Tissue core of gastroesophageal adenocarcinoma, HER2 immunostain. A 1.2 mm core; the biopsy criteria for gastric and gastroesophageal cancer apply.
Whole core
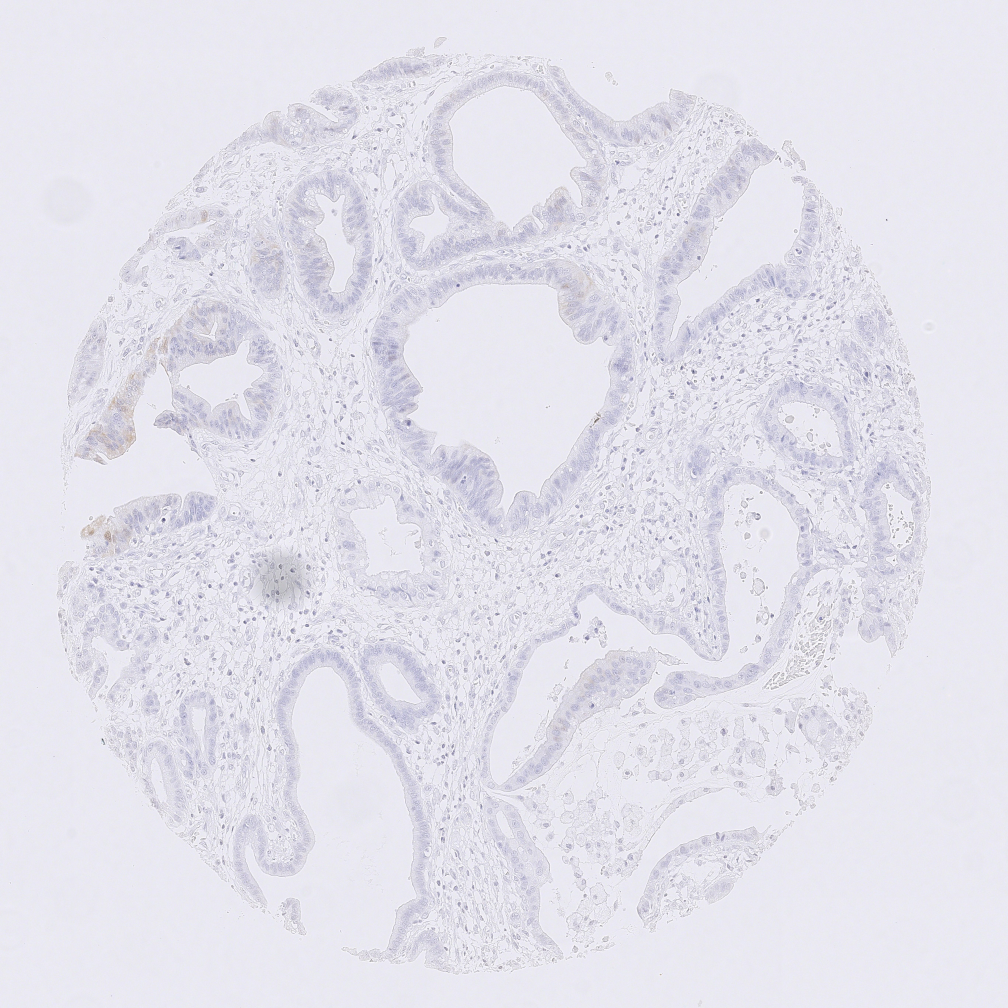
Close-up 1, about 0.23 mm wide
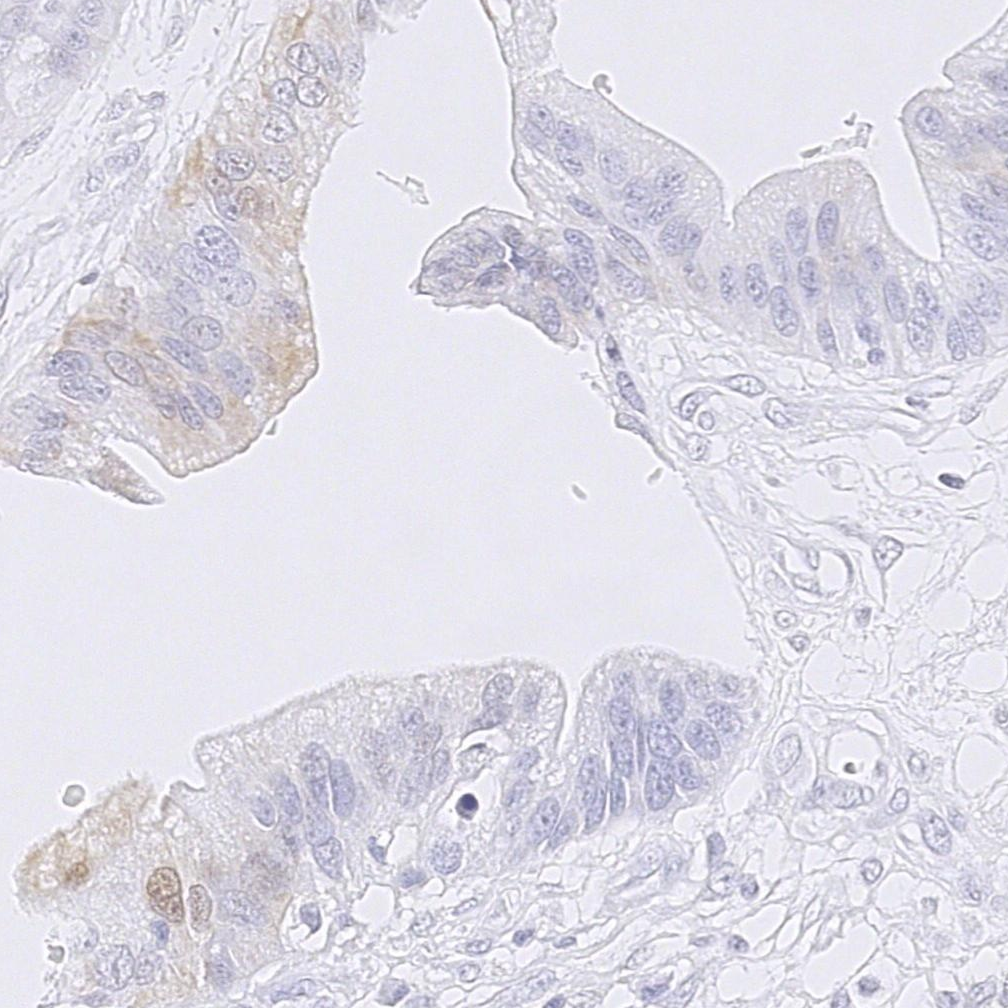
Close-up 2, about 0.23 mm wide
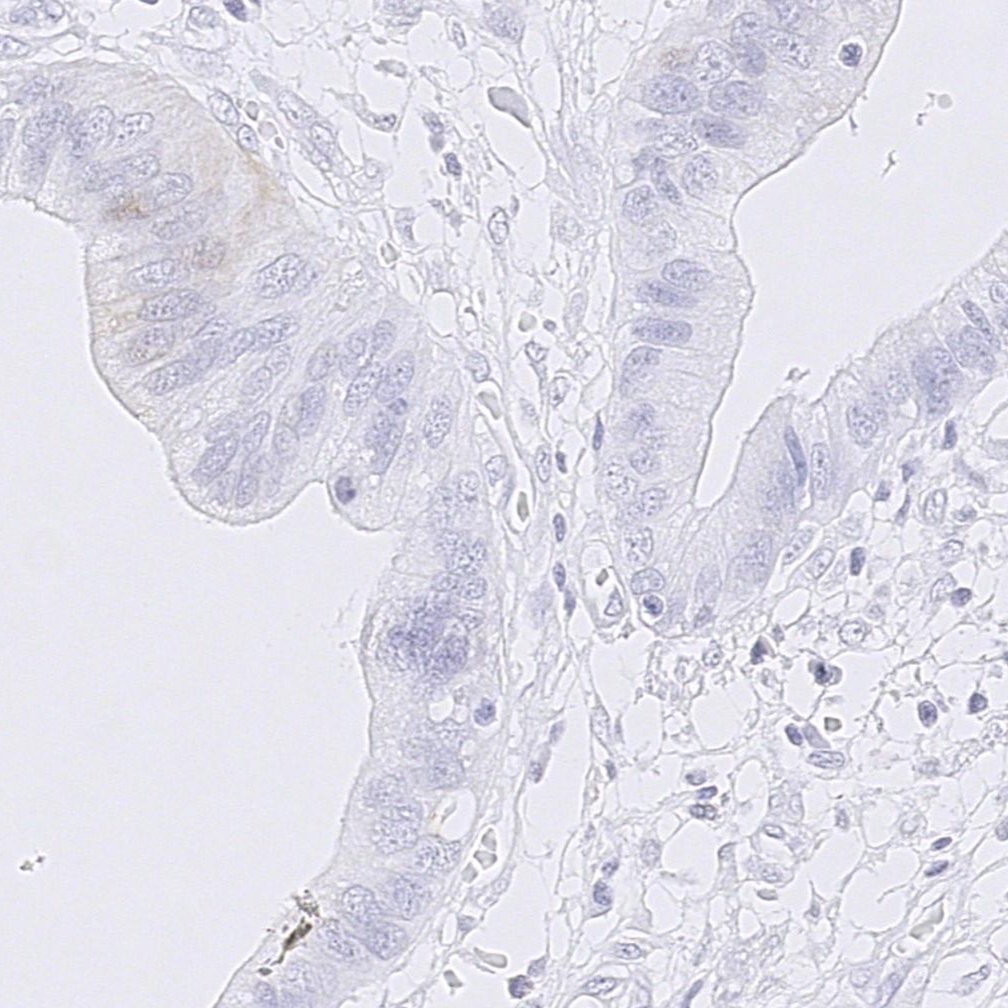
Score 0, which is negative.